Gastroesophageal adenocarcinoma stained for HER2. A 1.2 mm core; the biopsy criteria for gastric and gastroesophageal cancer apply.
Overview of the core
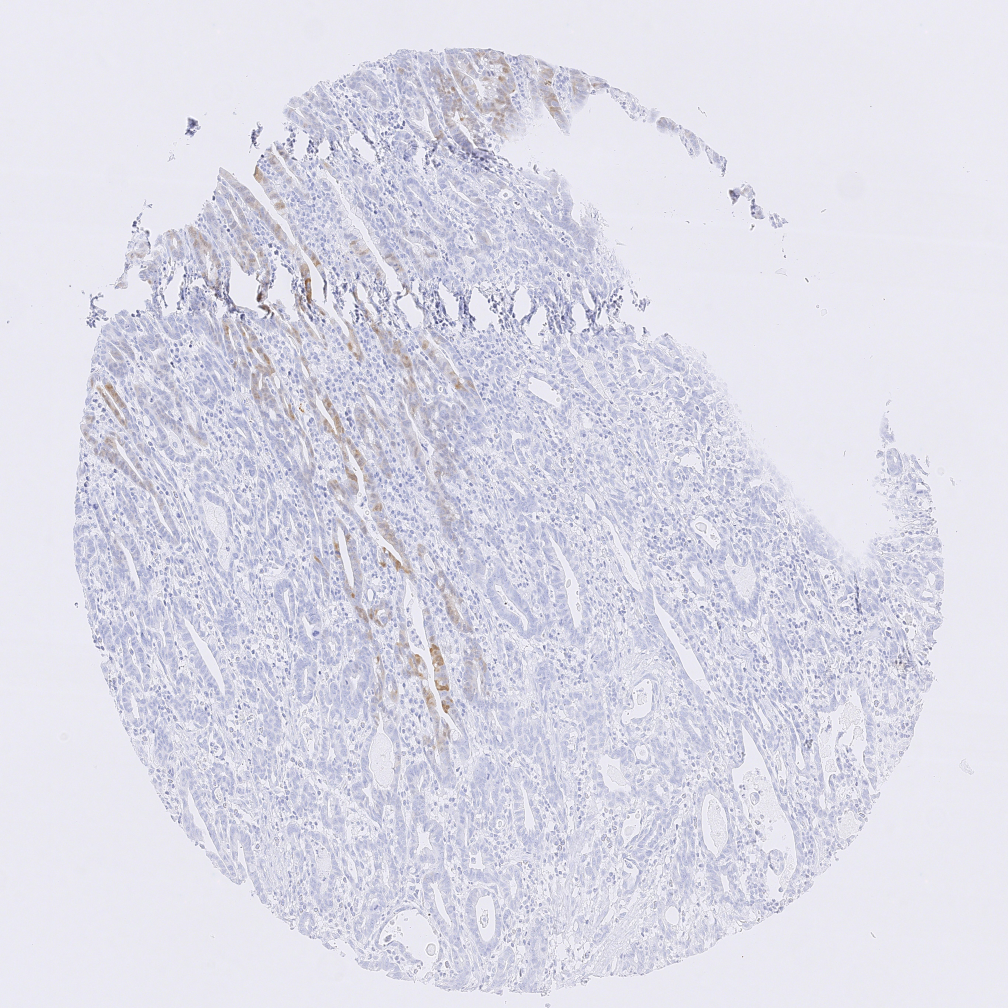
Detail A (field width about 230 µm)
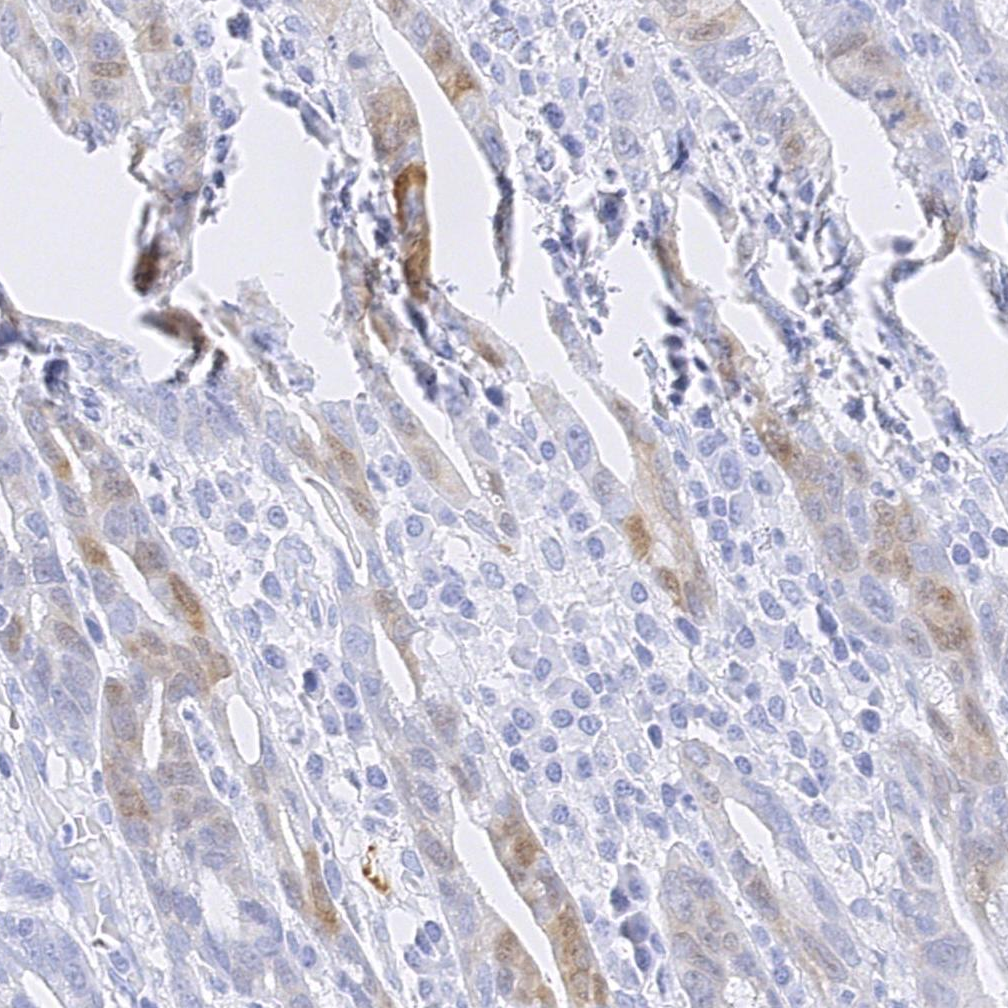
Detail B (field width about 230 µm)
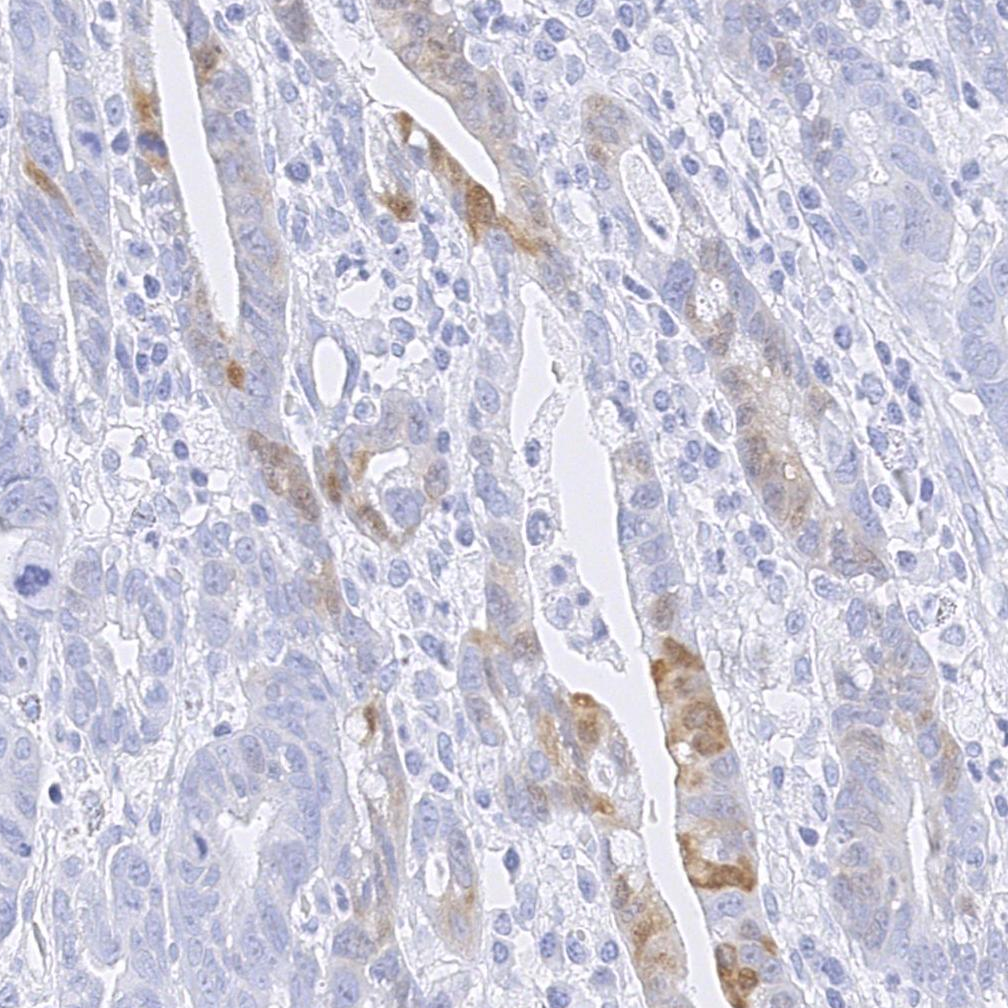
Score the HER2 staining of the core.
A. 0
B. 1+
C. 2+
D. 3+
B. 1+